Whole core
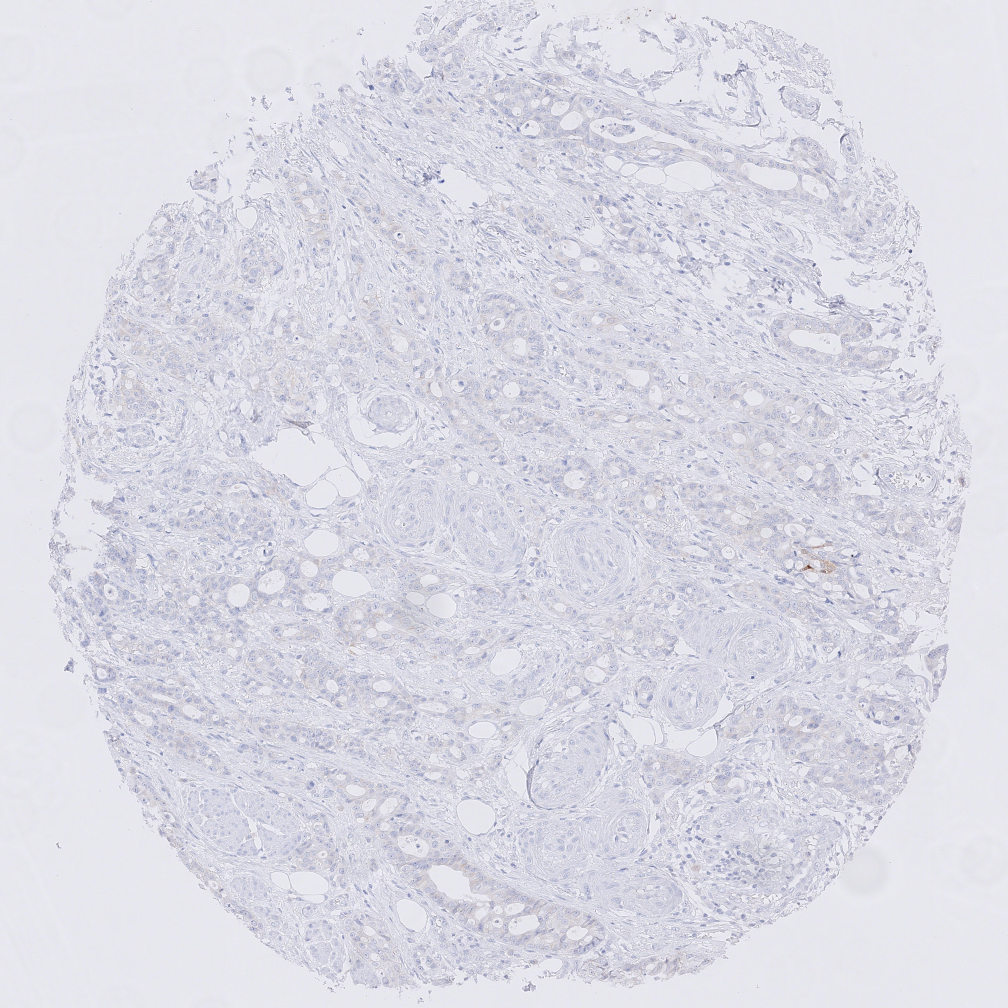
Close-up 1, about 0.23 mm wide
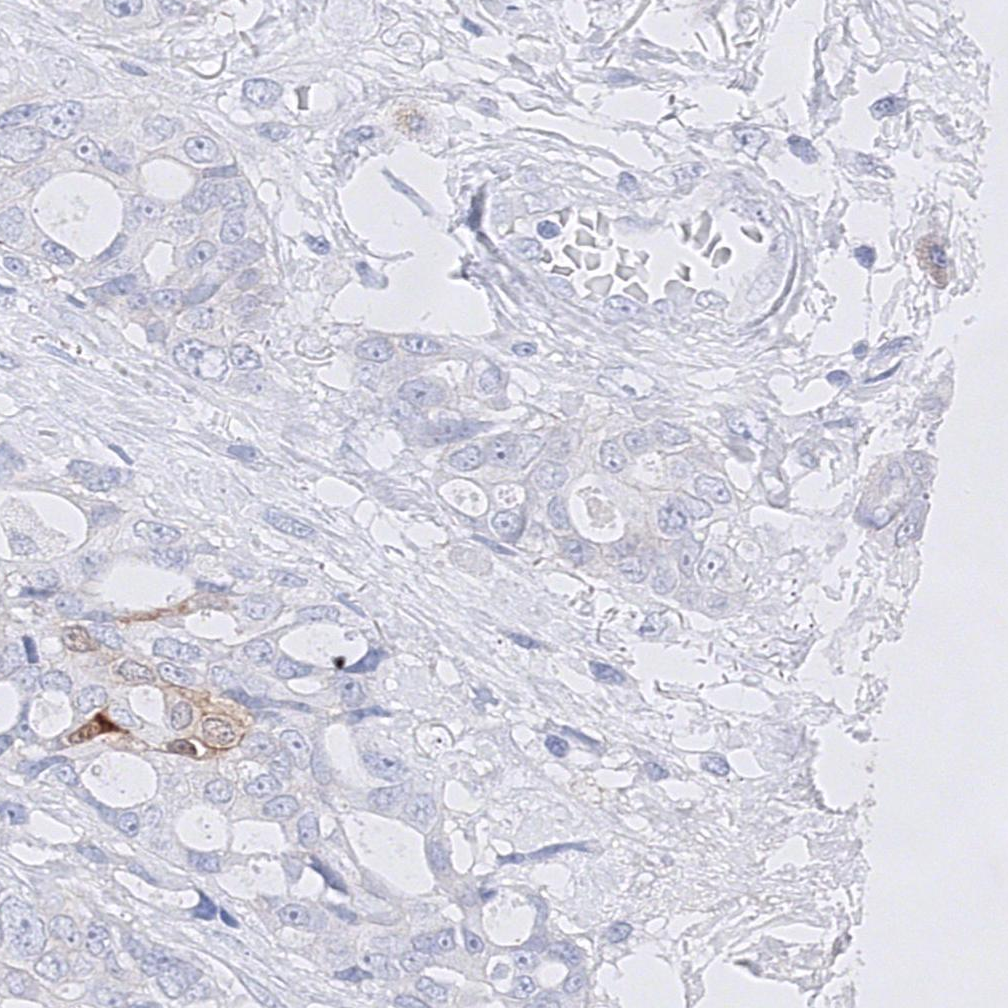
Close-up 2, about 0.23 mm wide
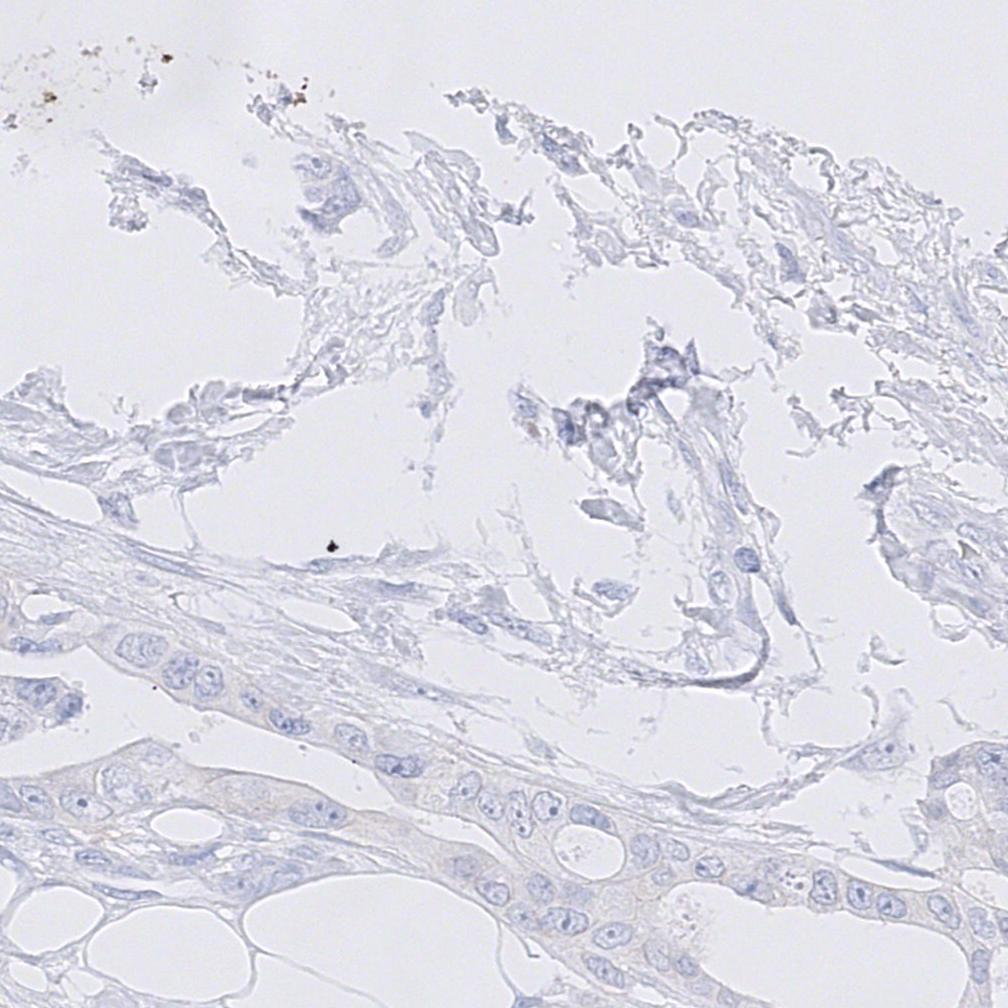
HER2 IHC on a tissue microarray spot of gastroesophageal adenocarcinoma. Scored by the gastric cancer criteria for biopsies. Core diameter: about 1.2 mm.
This core's HER2 status is negative.